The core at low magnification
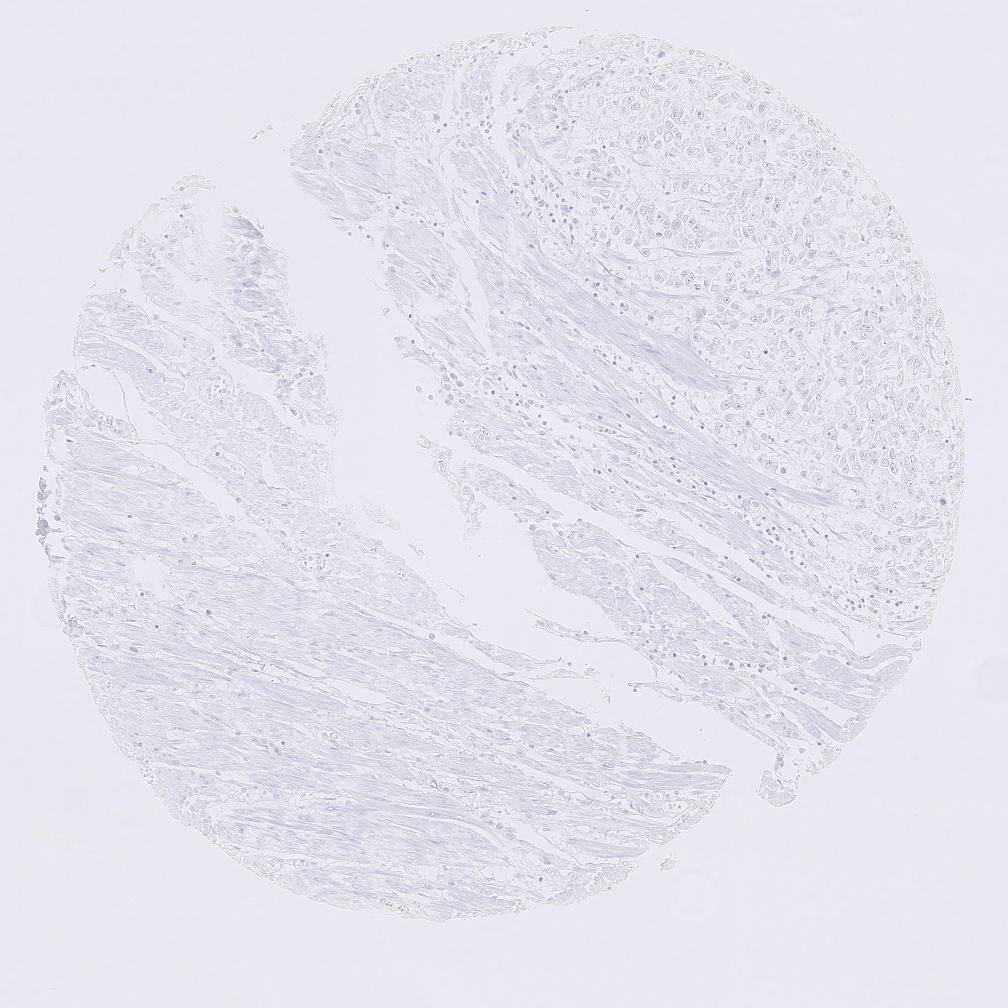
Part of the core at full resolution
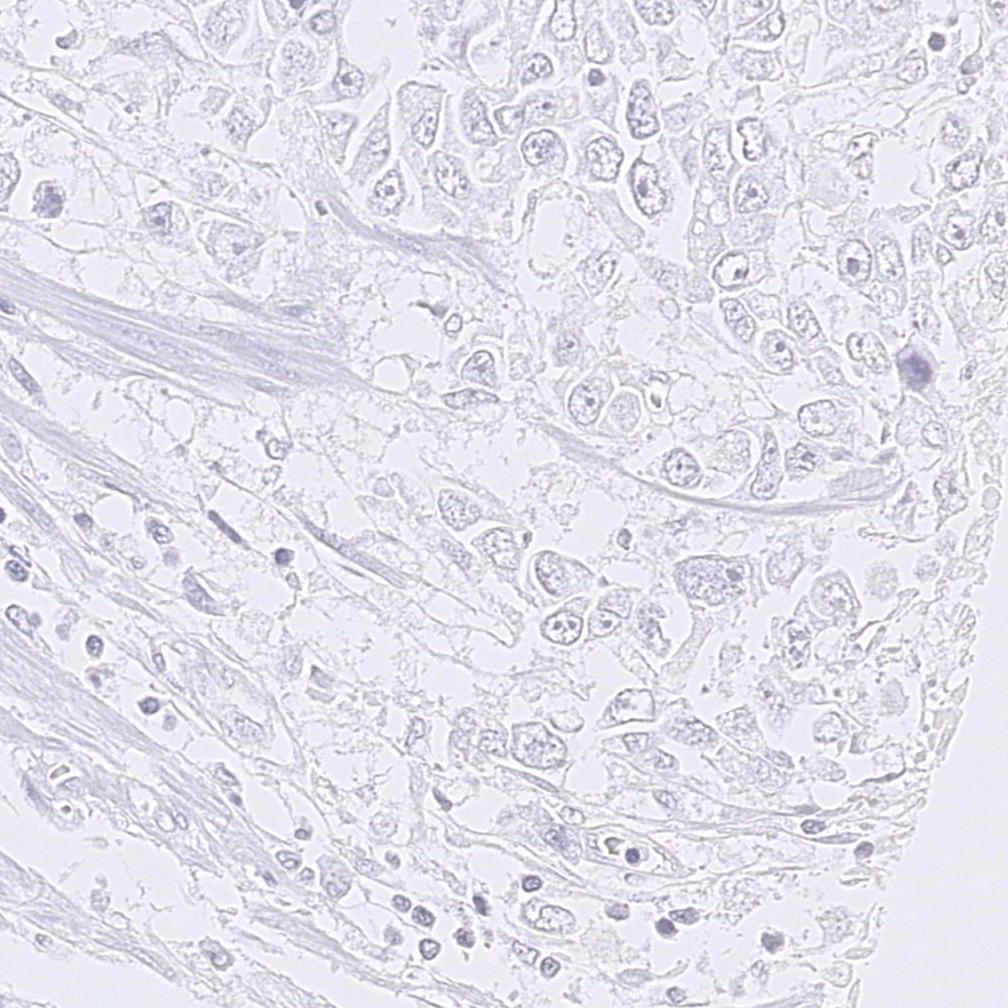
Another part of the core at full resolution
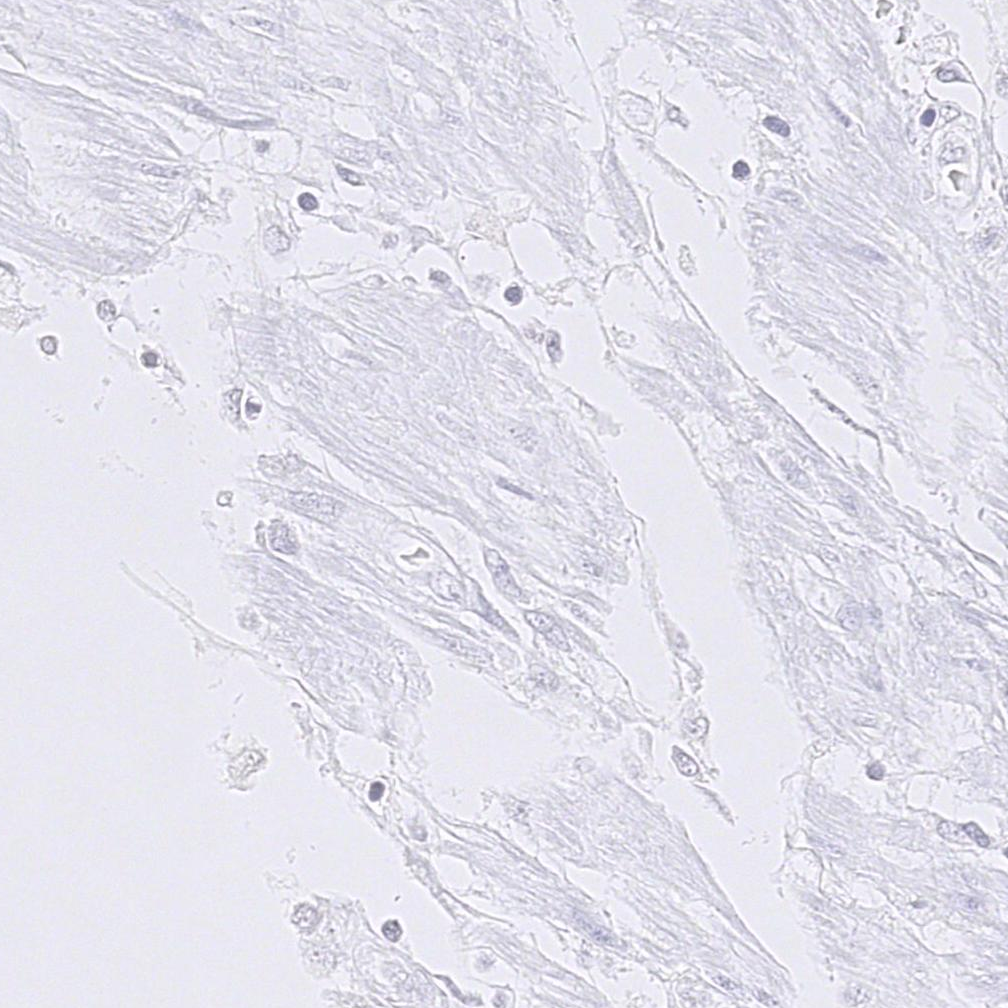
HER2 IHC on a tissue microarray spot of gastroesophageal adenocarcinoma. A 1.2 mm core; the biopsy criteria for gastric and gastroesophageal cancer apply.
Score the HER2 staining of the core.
Score 0, which is negative.